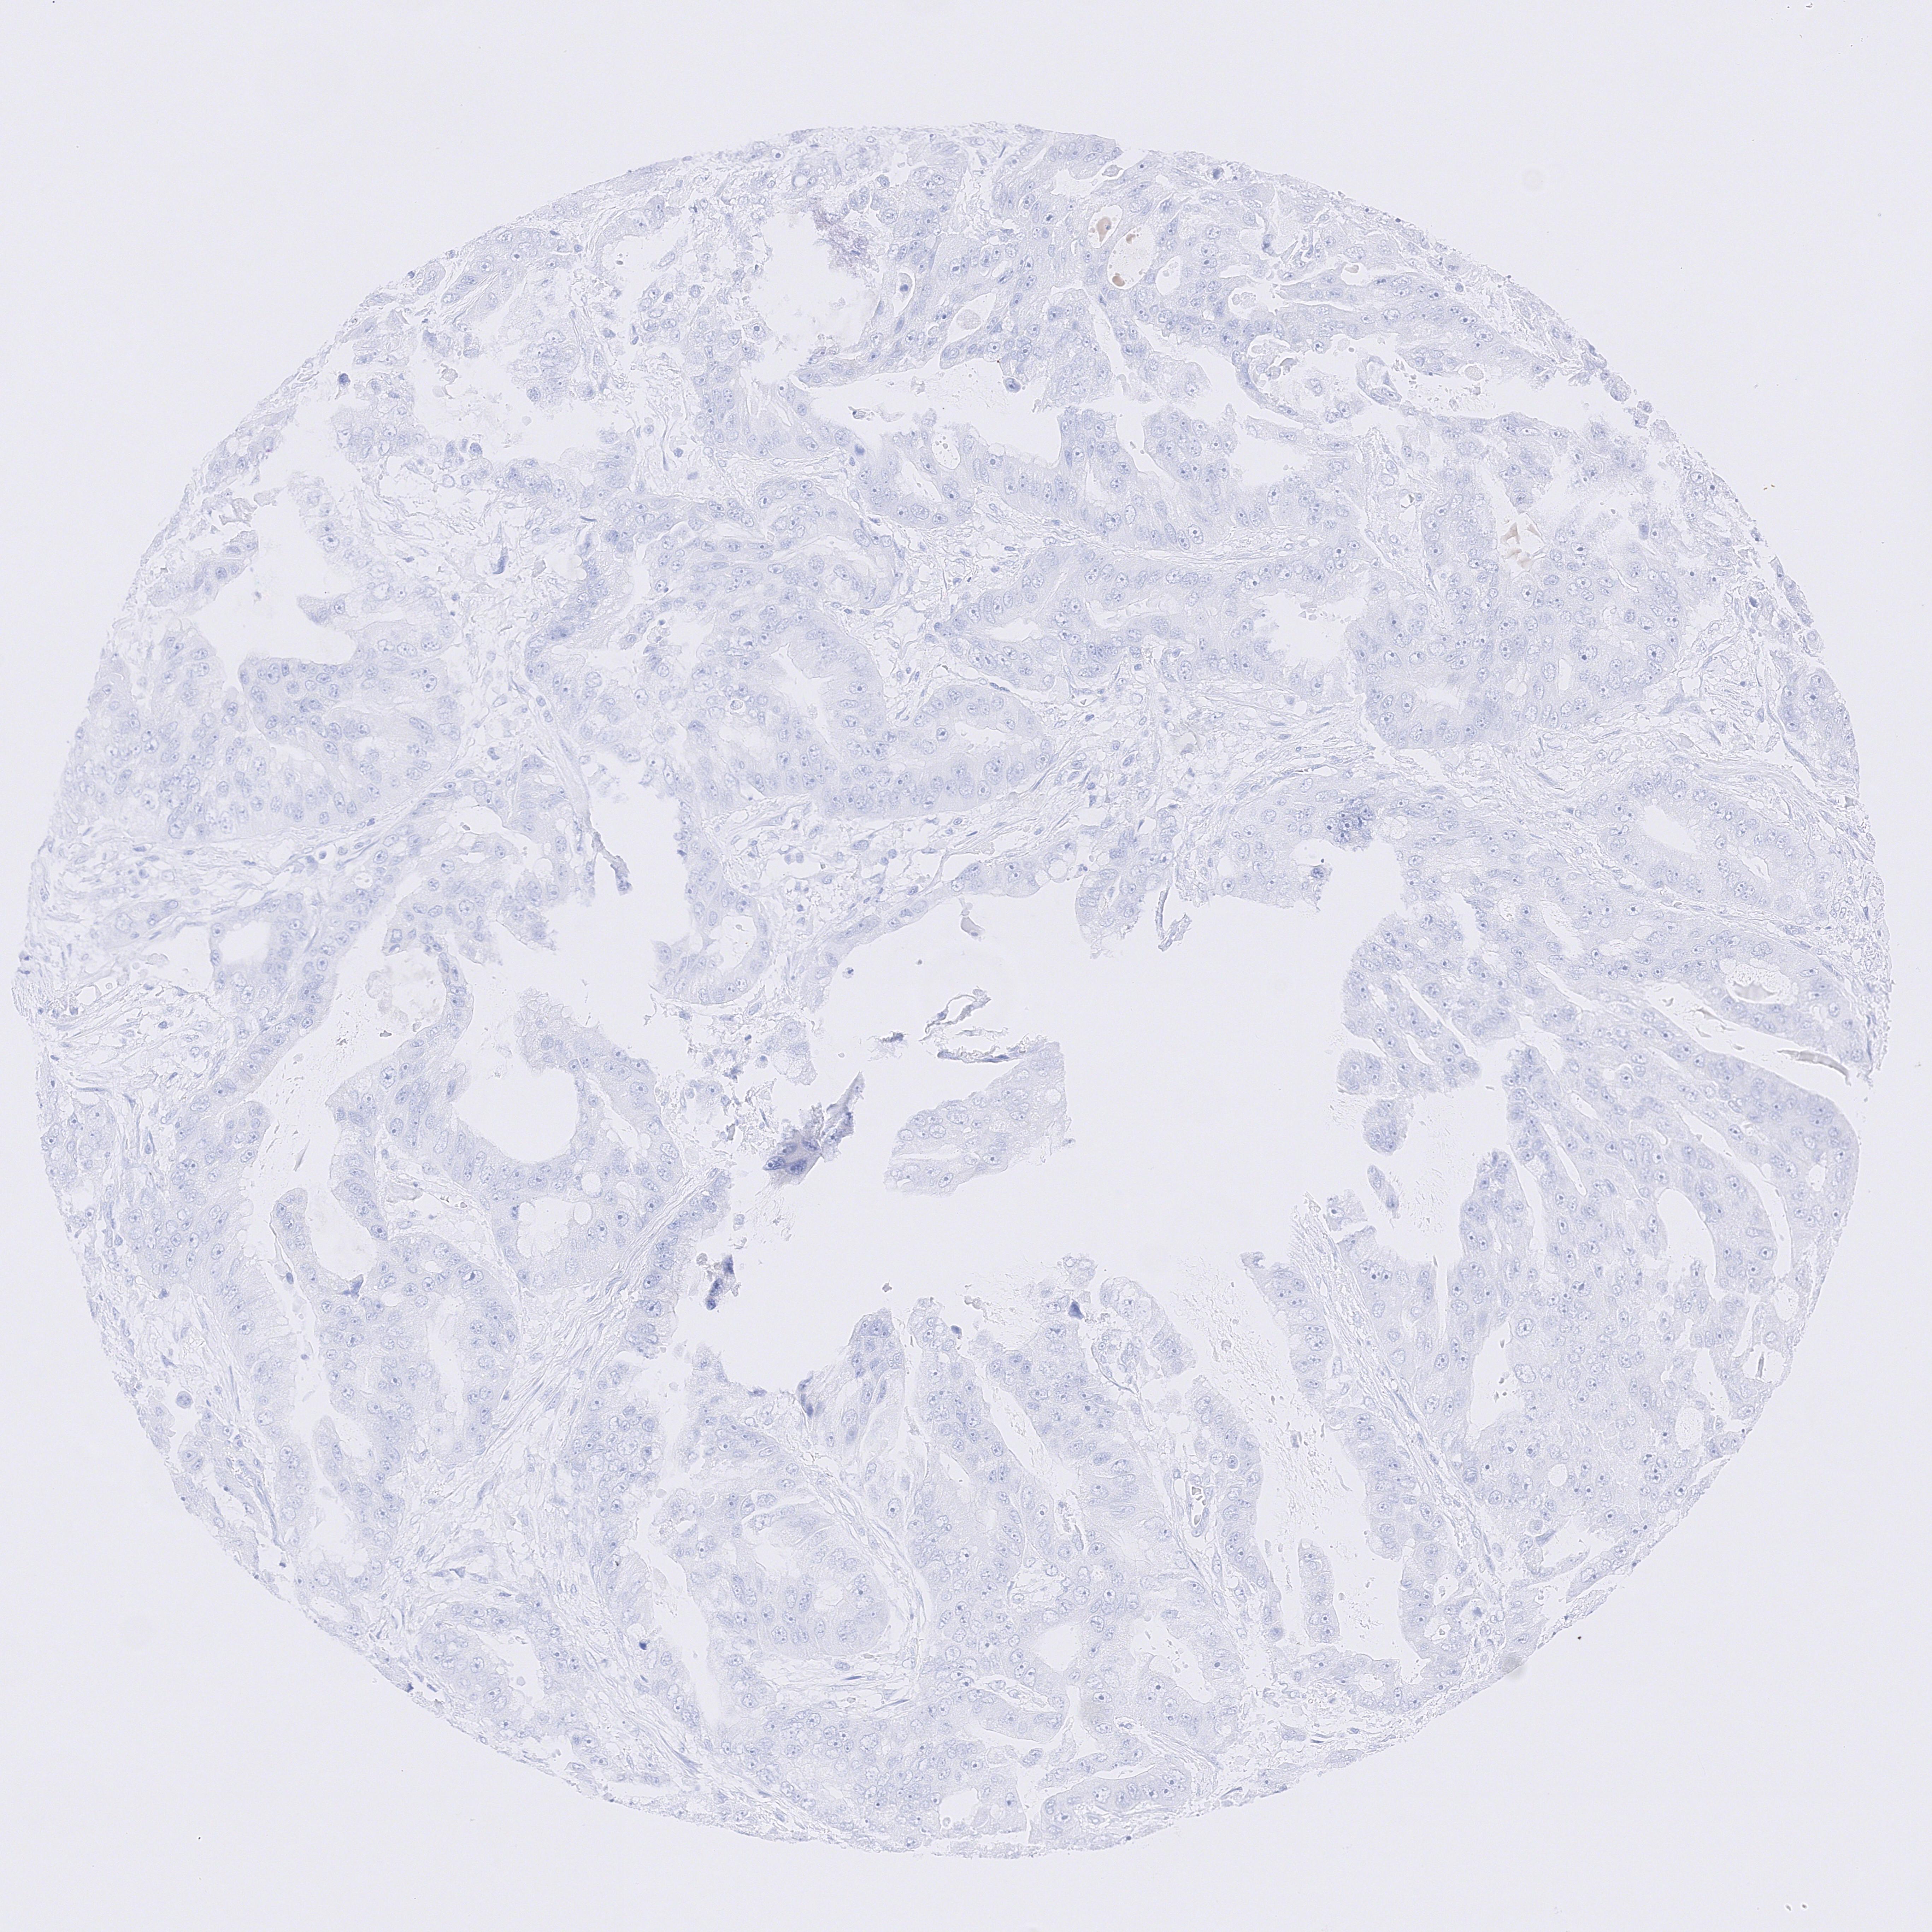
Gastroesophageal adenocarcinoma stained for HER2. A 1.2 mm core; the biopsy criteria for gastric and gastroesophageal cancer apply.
HER2 score: 0 (negative).